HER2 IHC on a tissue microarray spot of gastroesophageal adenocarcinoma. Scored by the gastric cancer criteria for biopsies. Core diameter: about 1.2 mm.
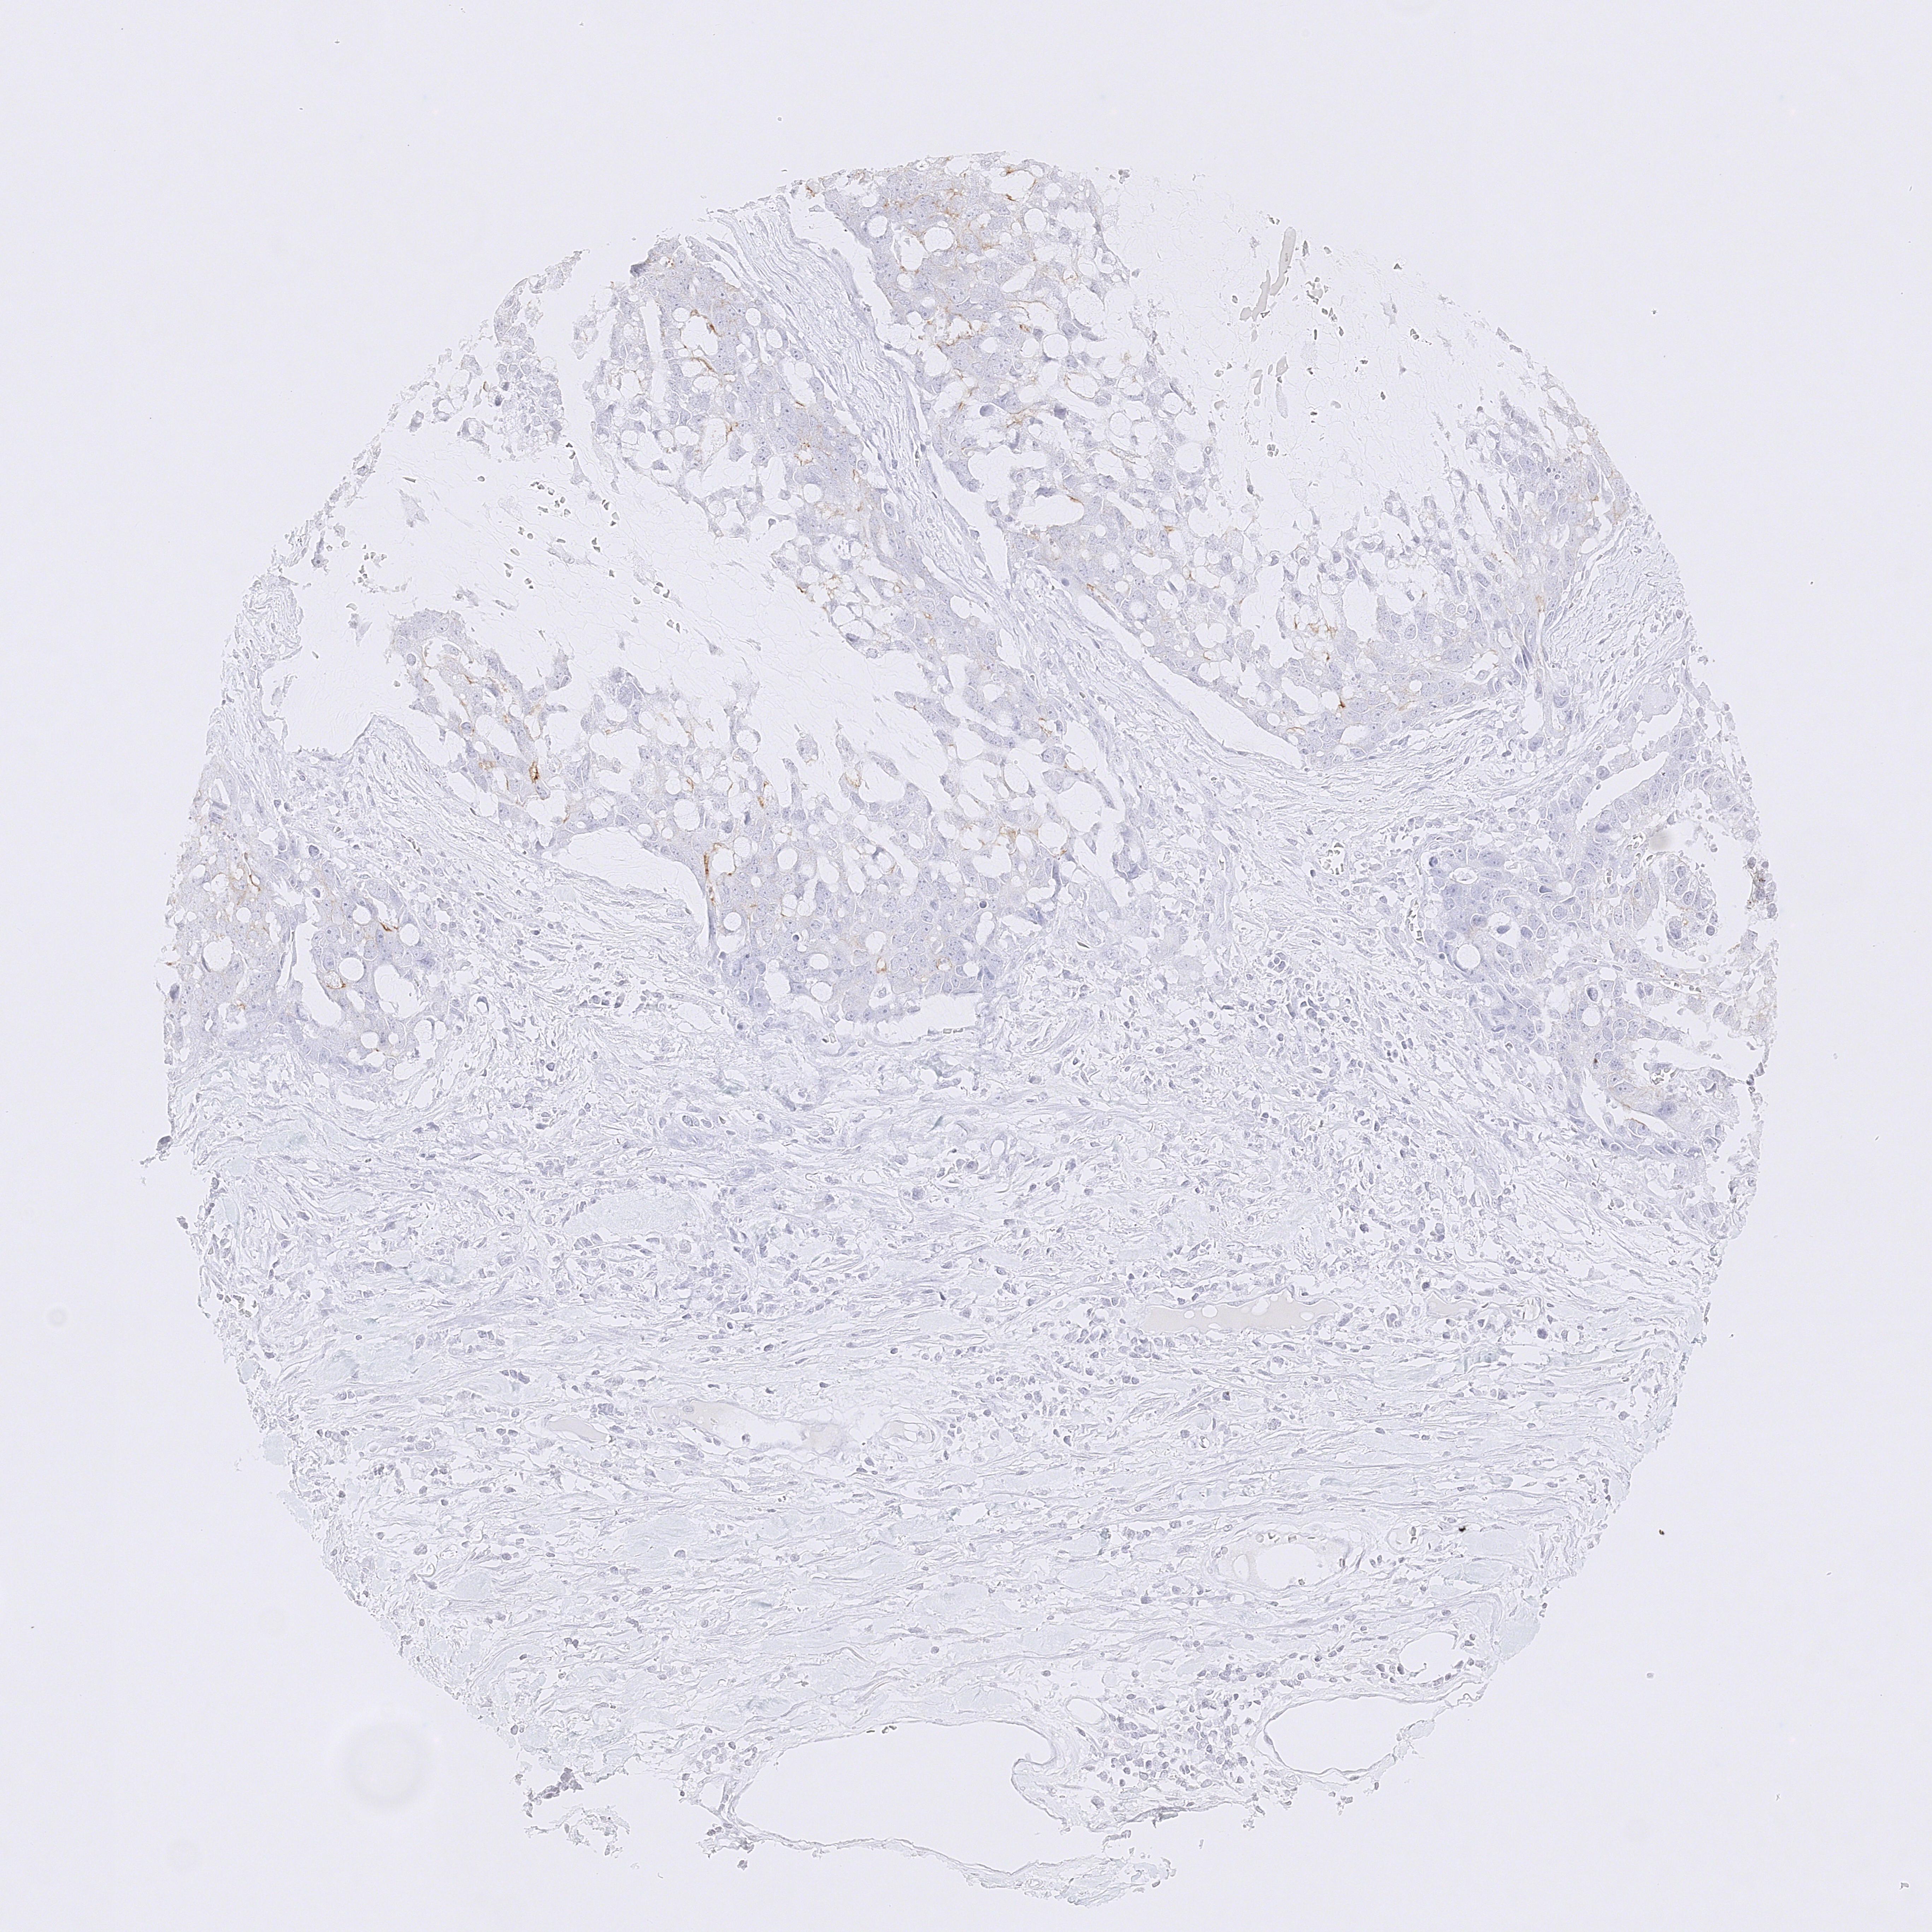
IHC score 0, negative.